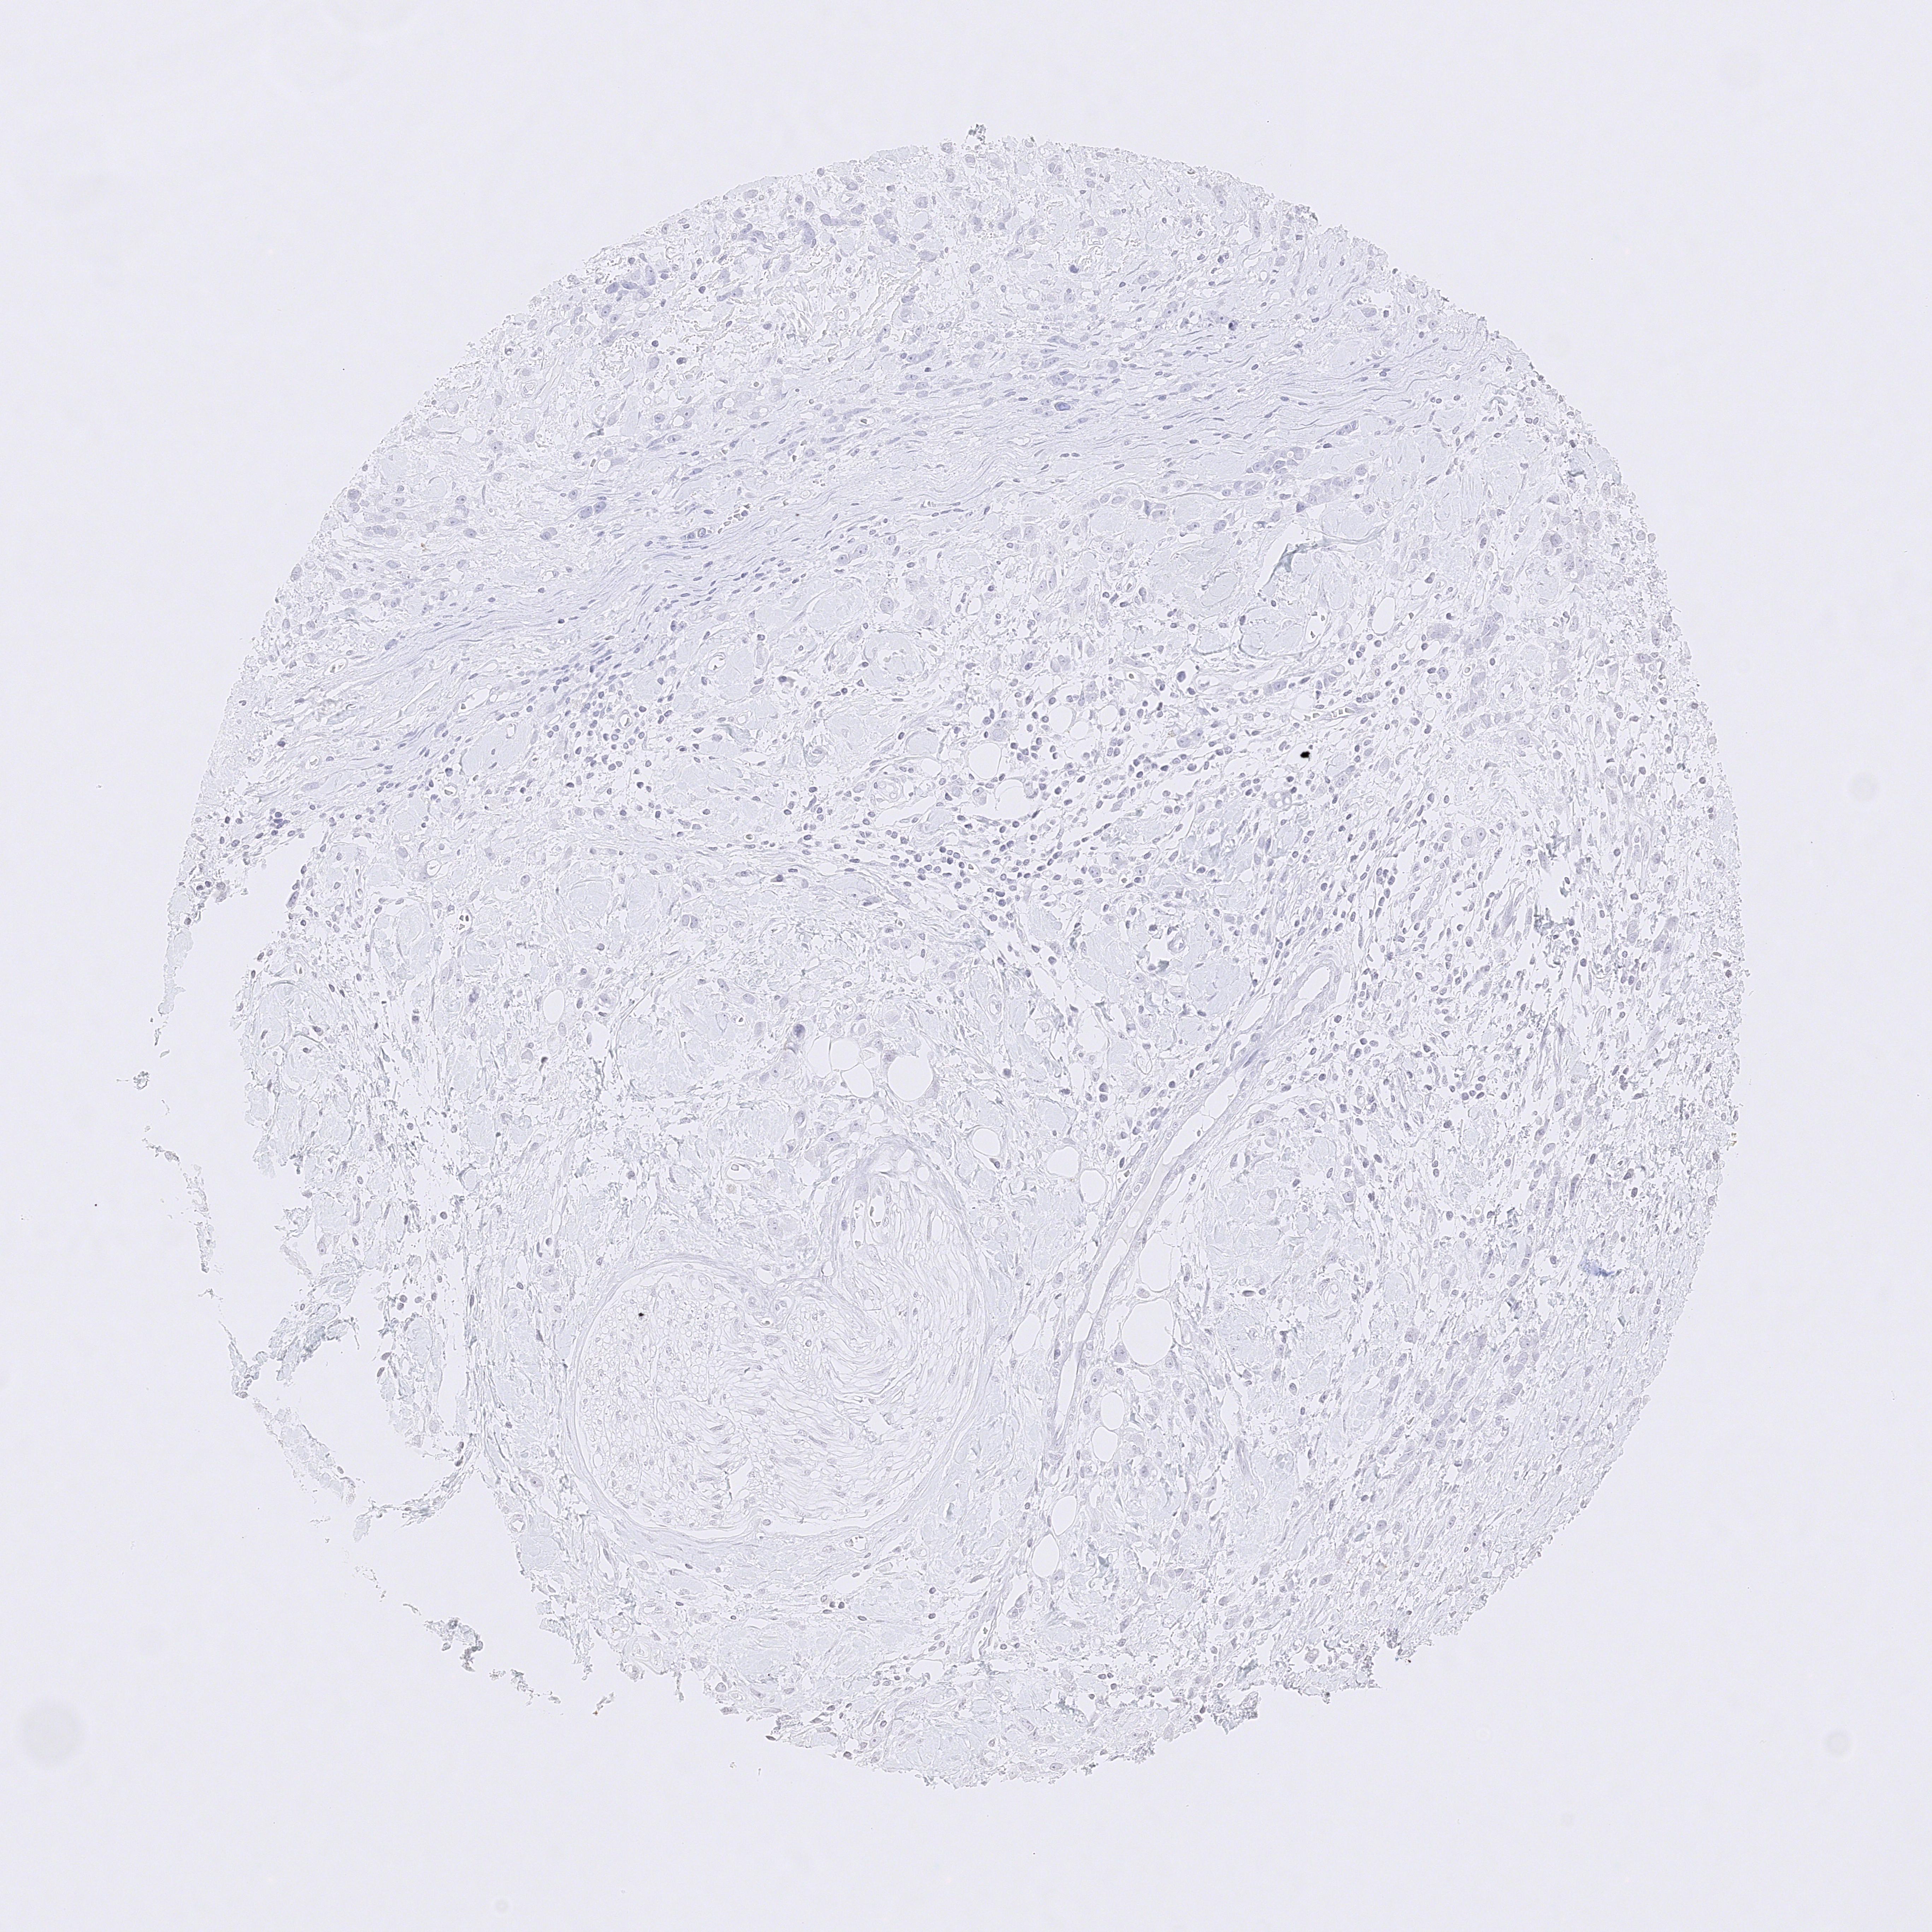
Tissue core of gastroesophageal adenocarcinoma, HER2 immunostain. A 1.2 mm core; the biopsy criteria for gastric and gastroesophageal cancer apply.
HER2 score: 0
Interpretation: negative